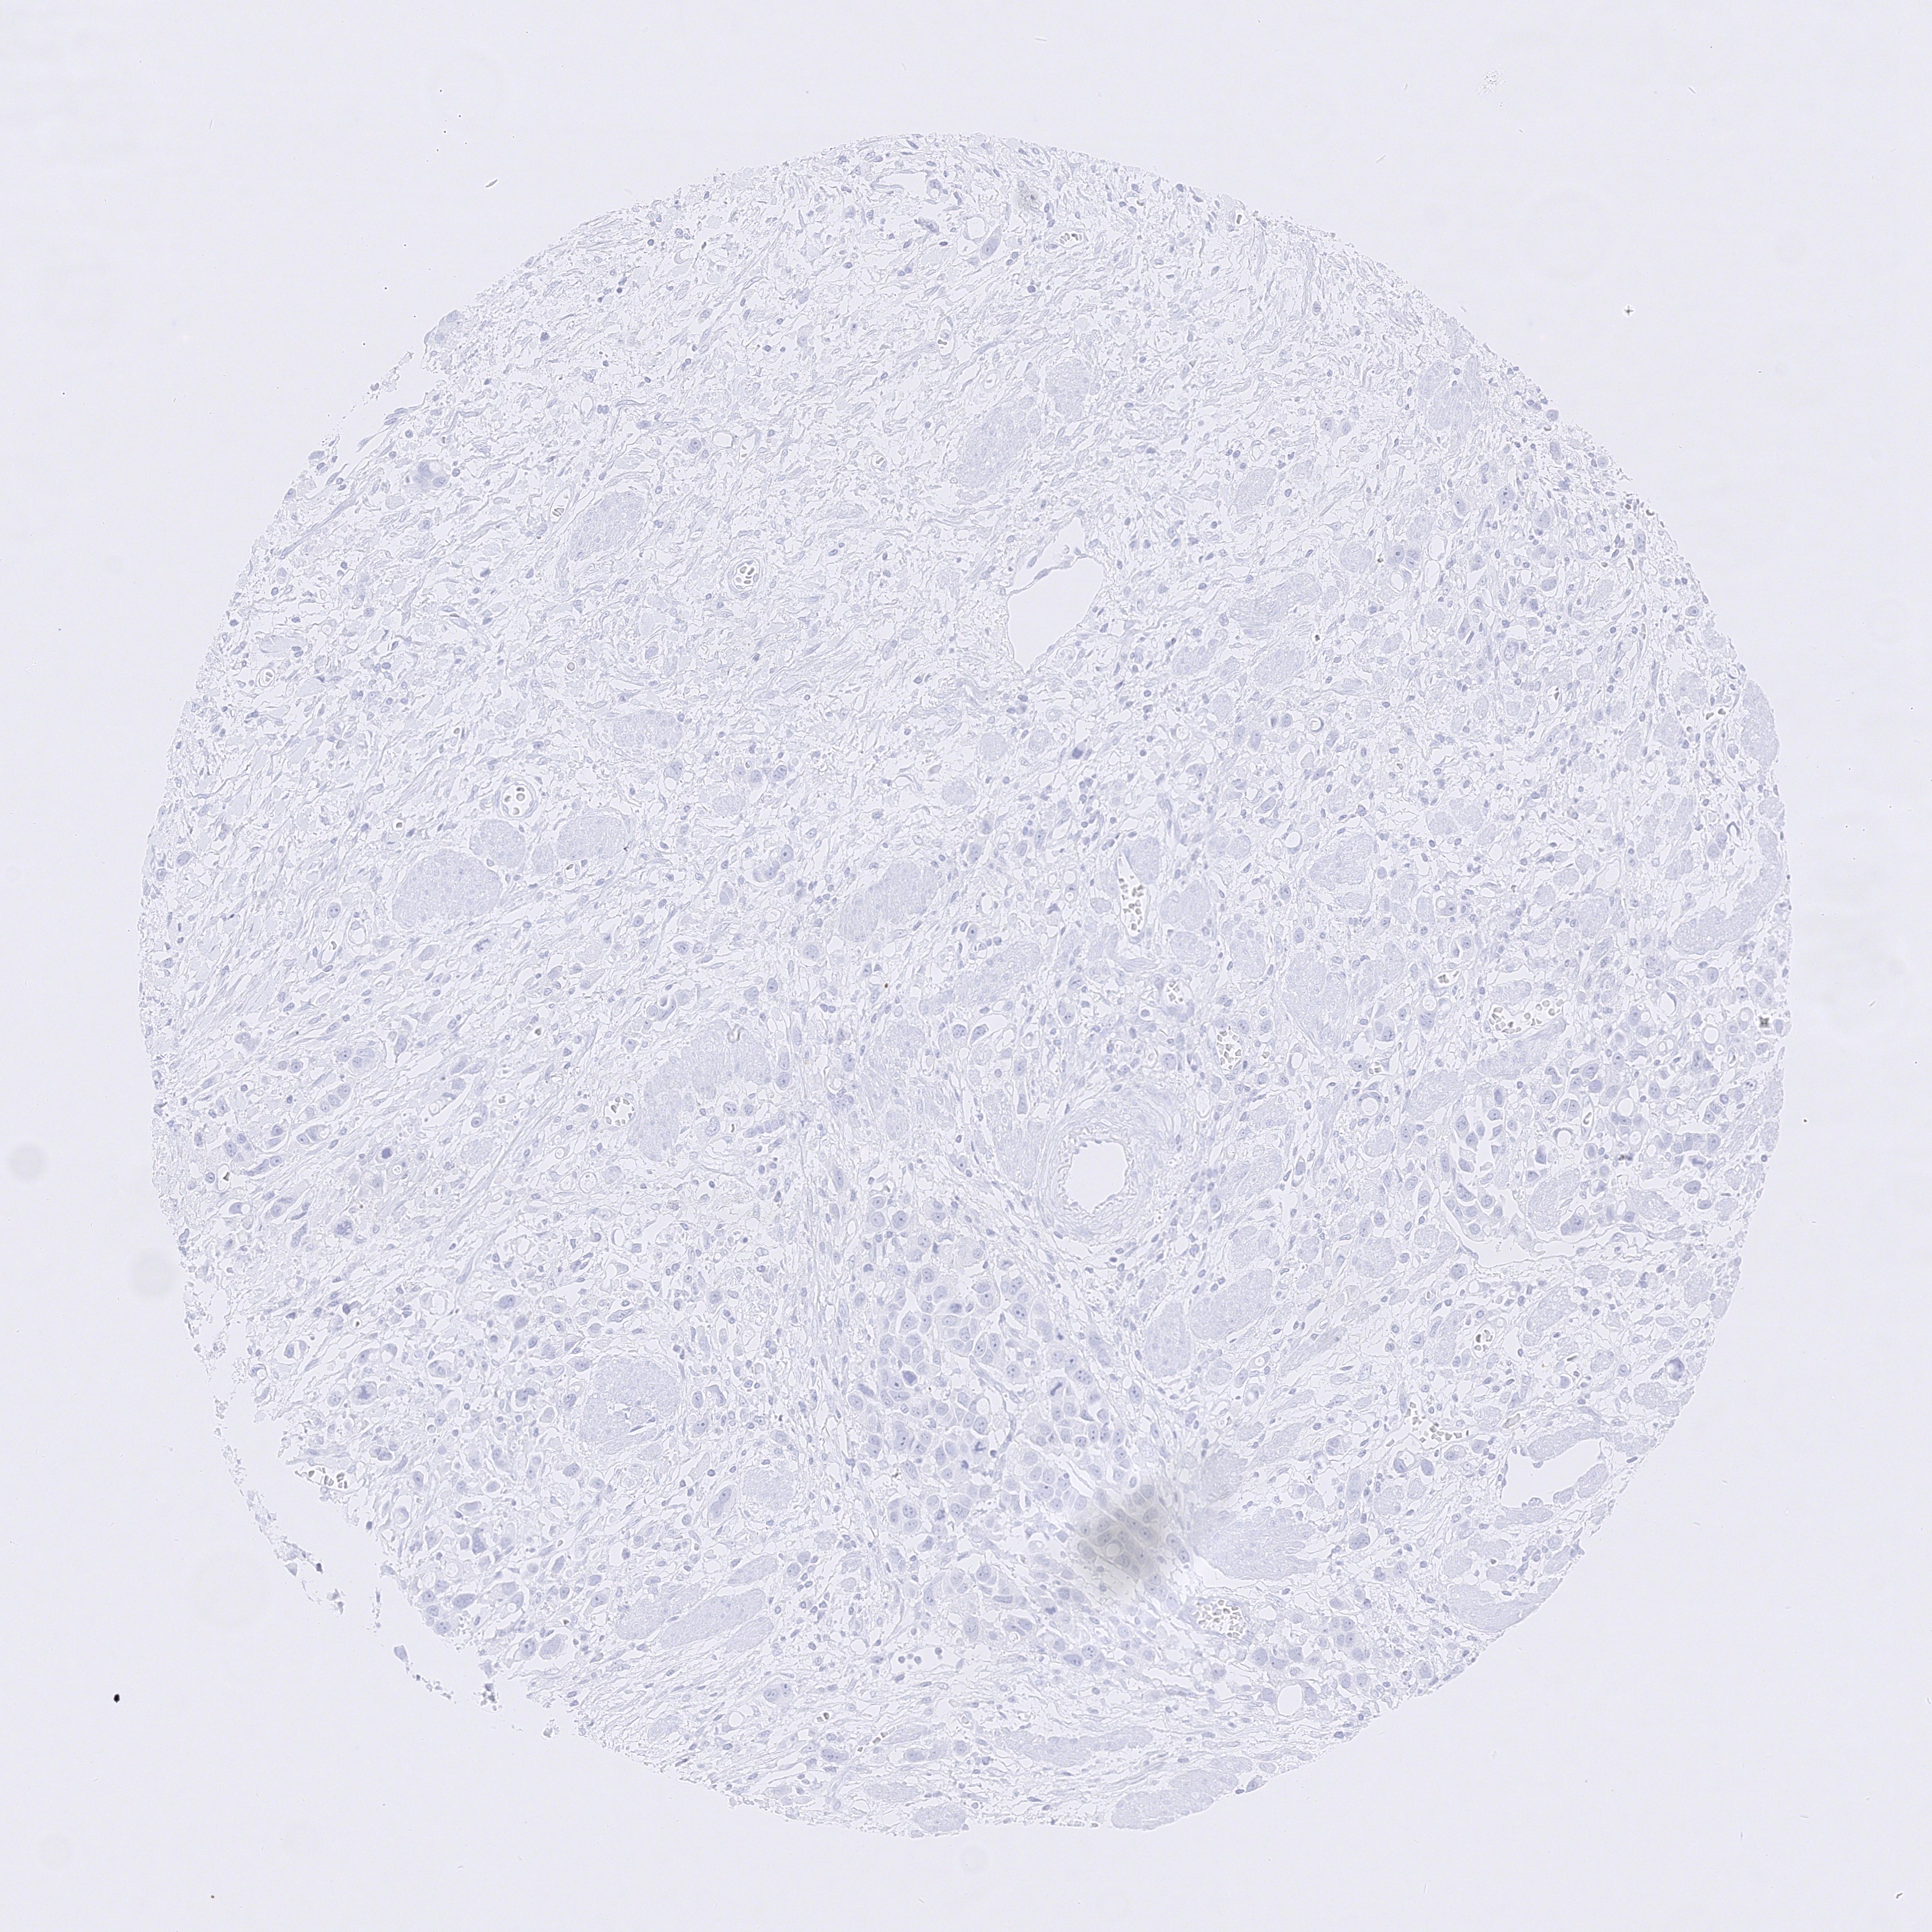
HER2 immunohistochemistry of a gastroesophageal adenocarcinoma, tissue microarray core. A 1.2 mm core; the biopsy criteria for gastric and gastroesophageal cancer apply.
HER2 score: 0 (negative).